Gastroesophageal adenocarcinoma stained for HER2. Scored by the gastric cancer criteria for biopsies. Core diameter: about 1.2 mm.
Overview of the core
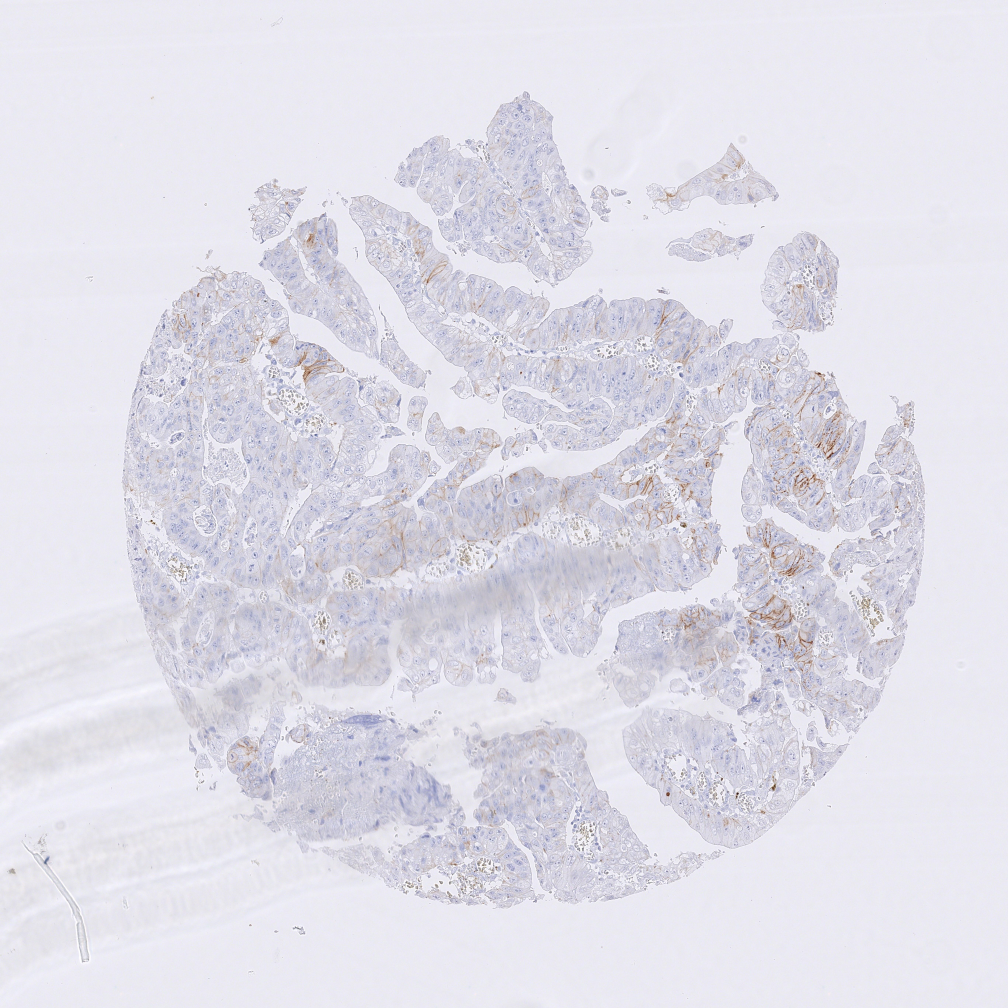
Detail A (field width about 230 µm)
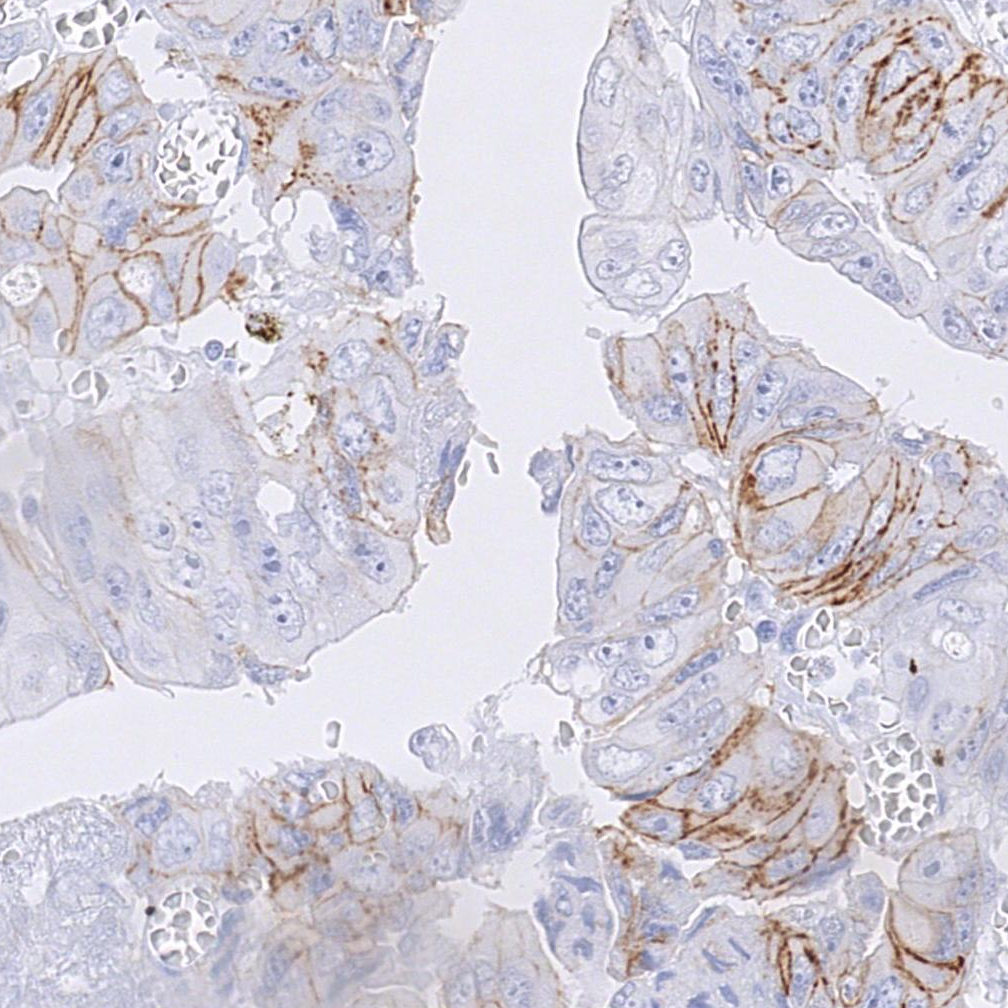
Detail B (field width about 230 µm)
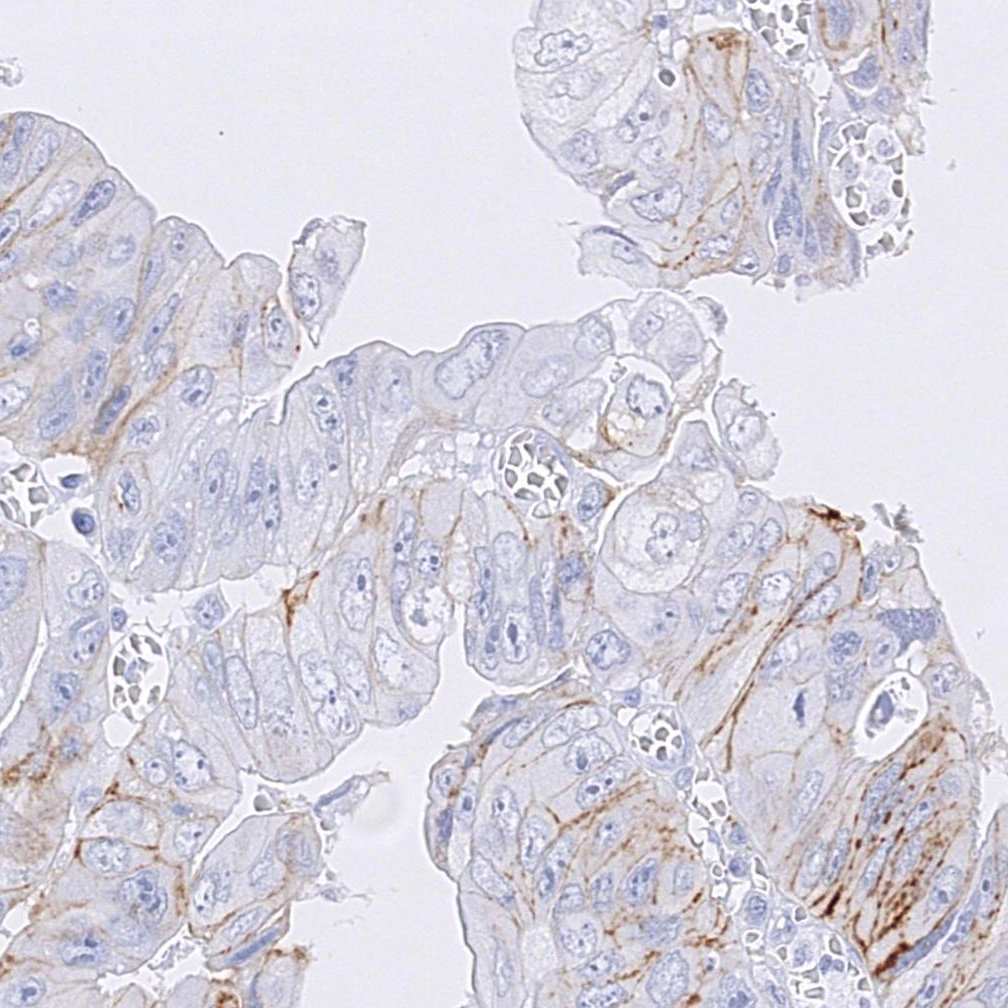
IHC score 2+, equivocal.
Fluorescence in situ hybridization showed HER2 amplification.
IHC 2+ with this result gives a final HER2 status of positive.